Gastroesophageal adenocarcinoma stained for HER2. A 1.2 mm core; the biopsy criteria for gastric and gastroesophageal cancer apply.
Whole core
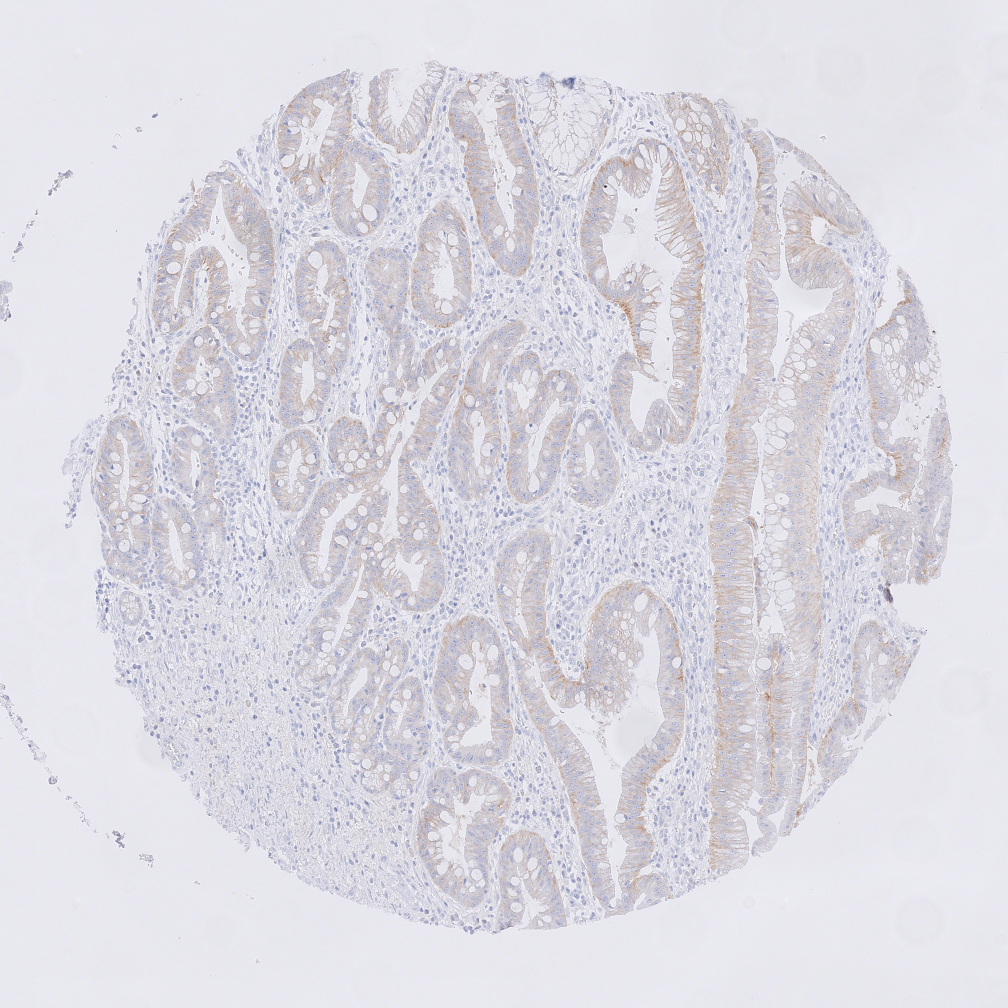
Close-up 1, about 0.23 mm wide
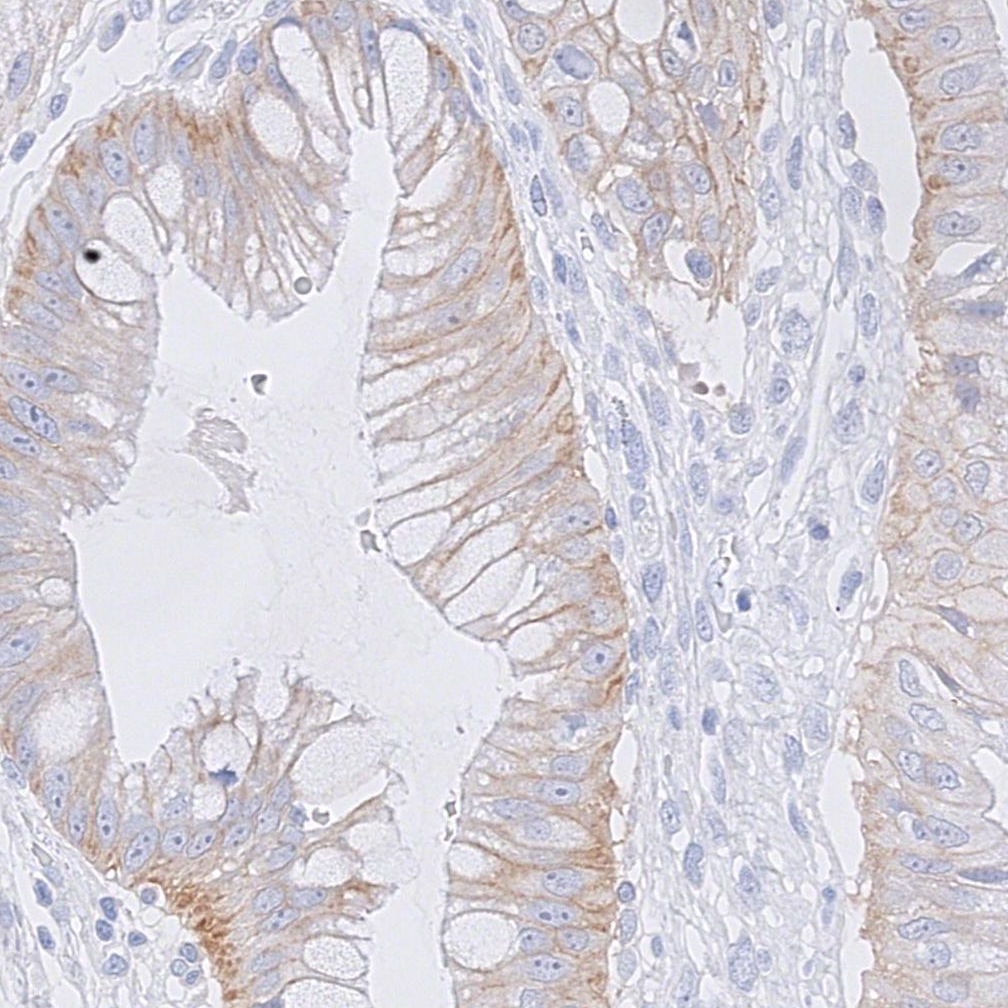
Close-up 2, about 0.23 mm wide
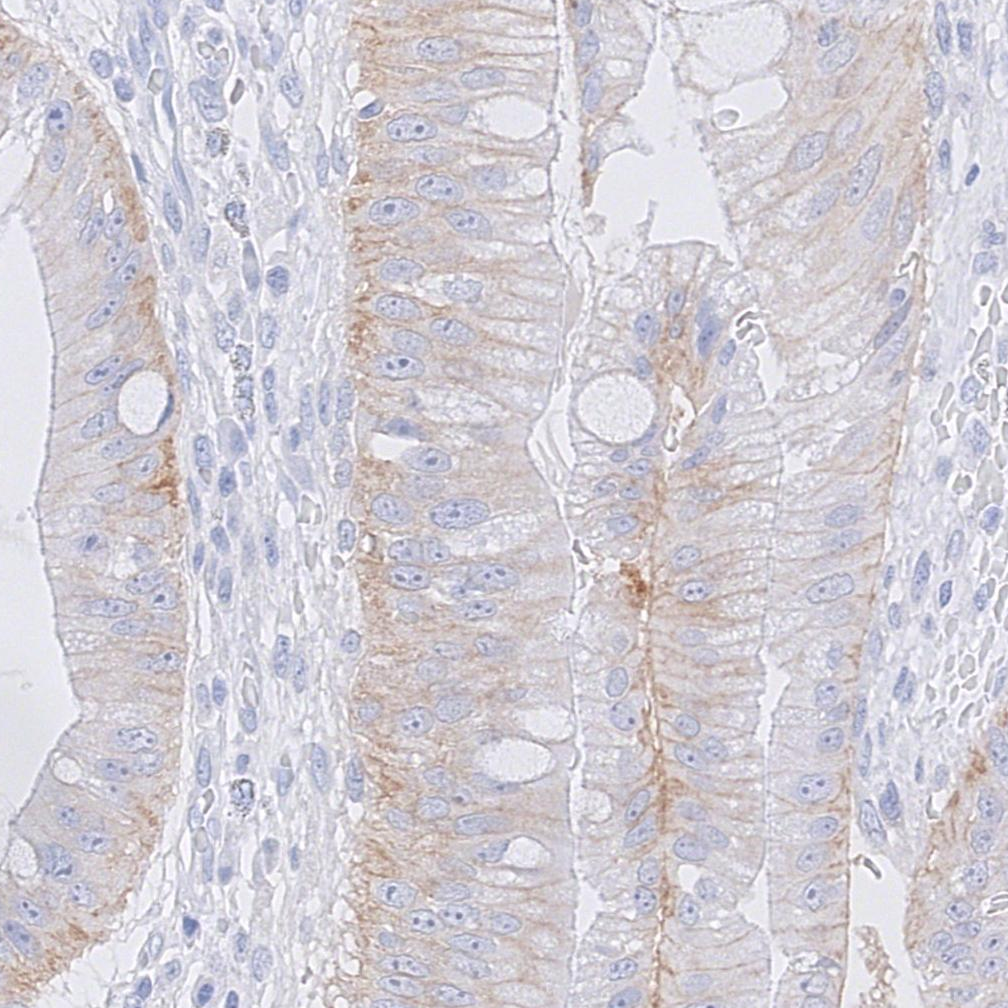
{"her2_status": "negative"}